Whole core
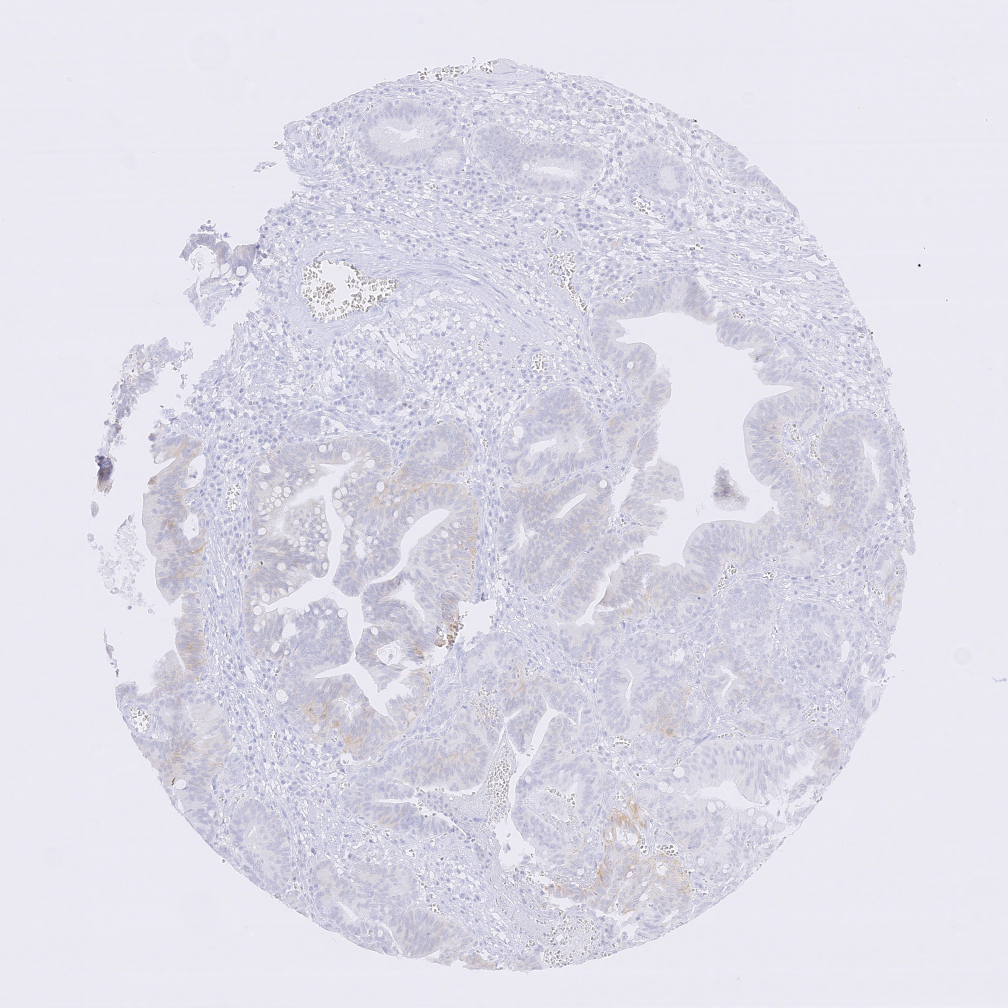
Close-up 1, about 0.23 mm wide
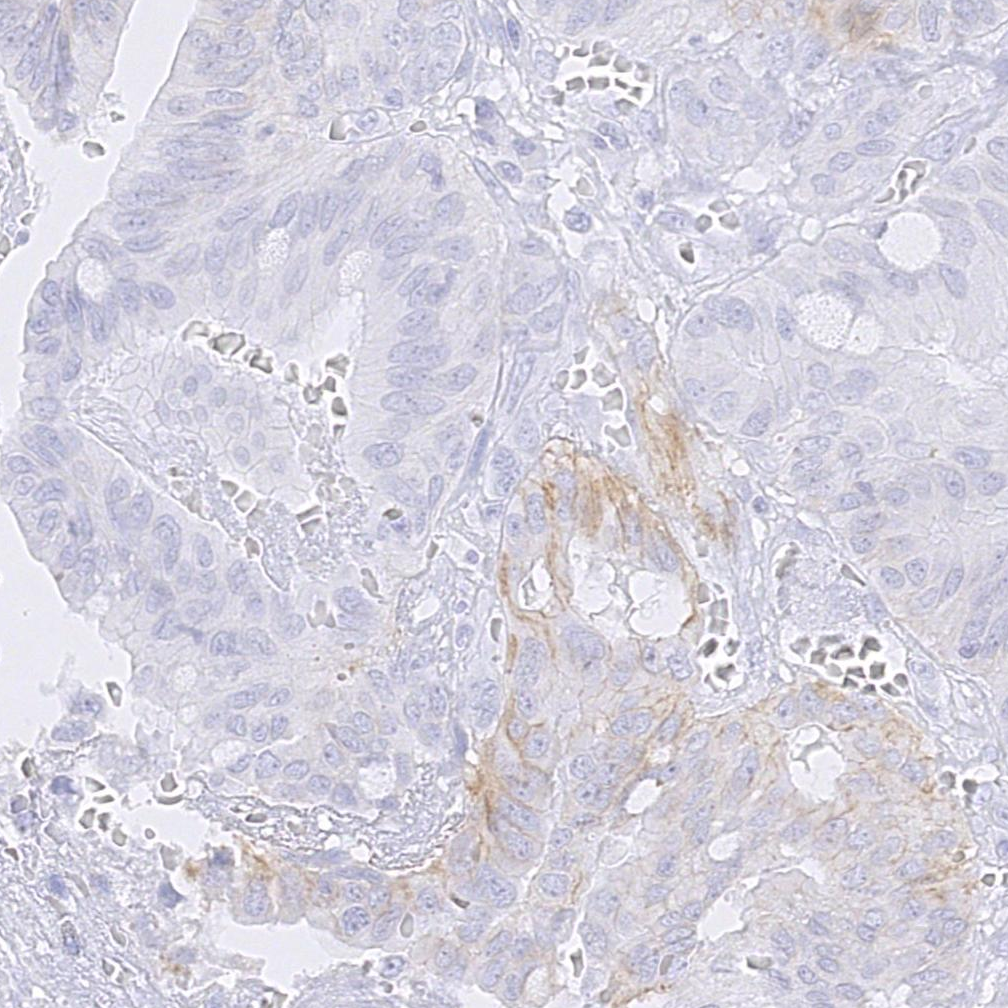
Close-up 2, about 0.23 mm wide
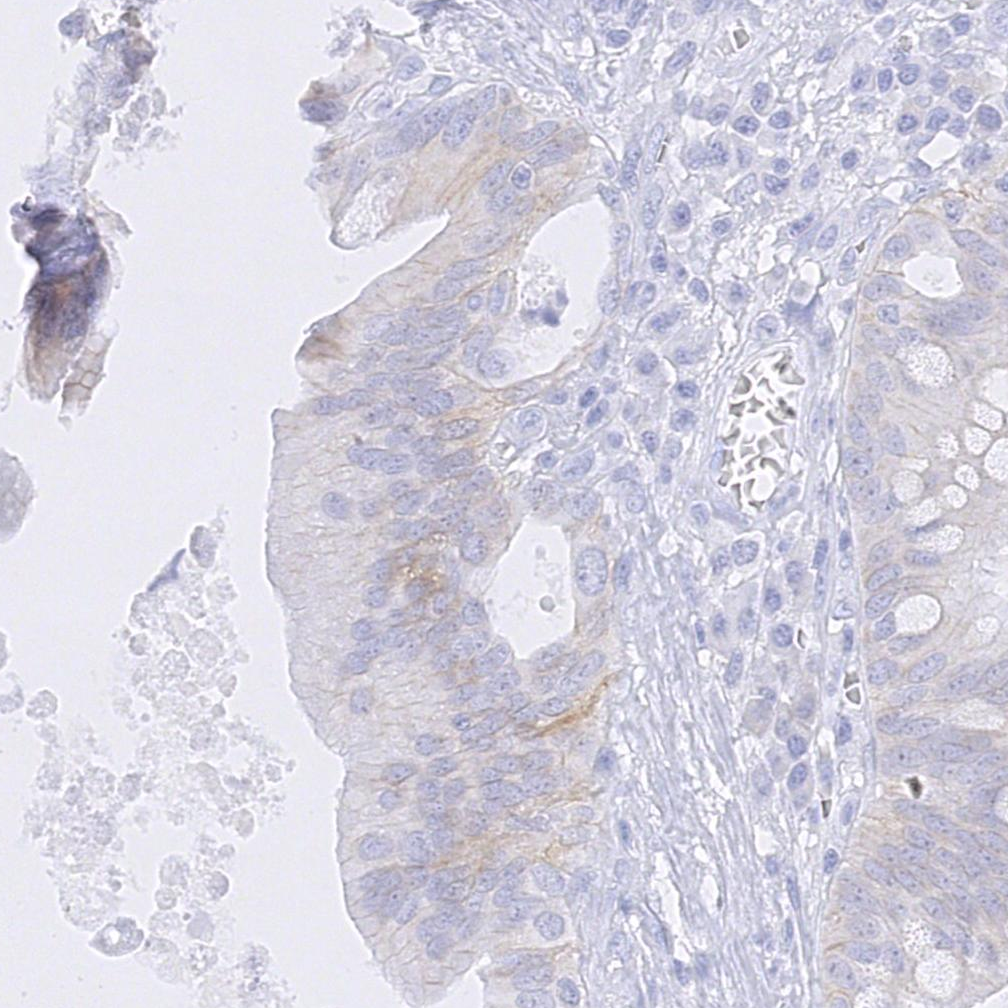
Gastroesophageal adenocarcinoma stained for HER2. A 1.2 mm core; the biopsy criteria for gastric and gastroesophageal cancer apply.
Score 0, which is negative.